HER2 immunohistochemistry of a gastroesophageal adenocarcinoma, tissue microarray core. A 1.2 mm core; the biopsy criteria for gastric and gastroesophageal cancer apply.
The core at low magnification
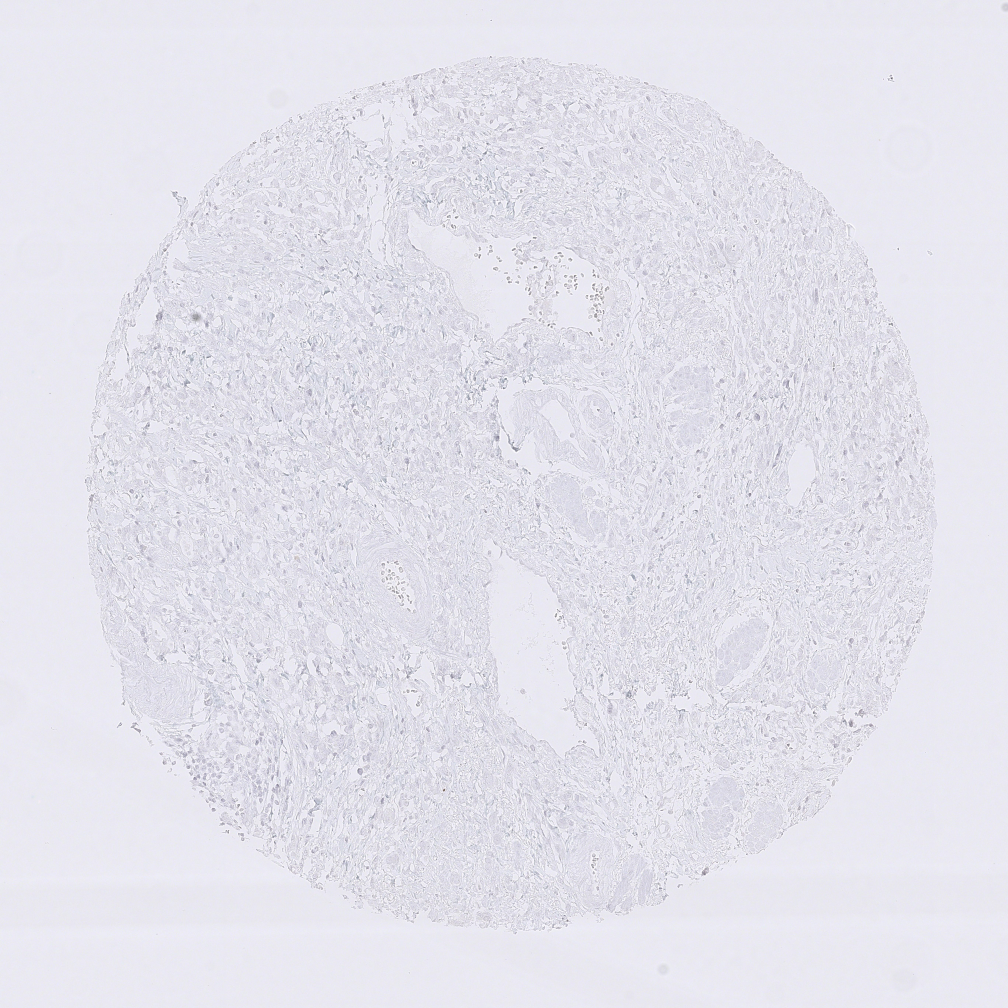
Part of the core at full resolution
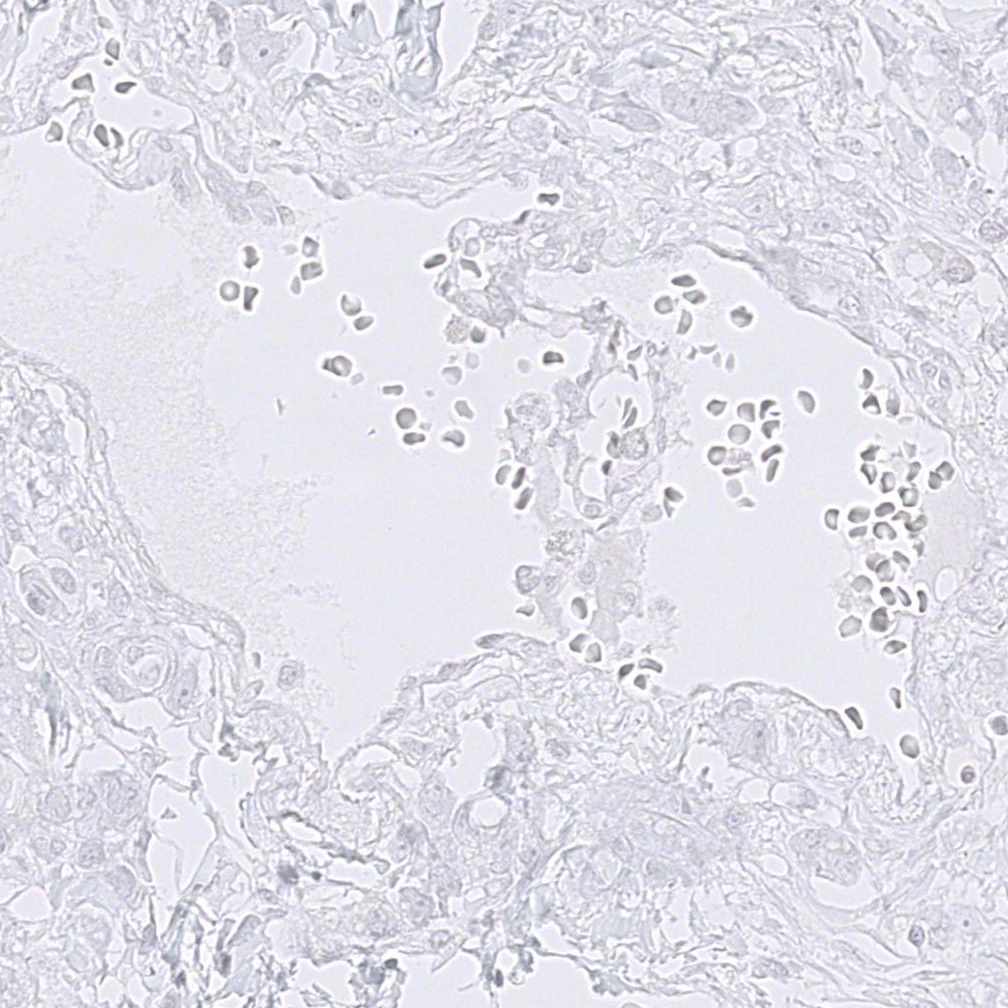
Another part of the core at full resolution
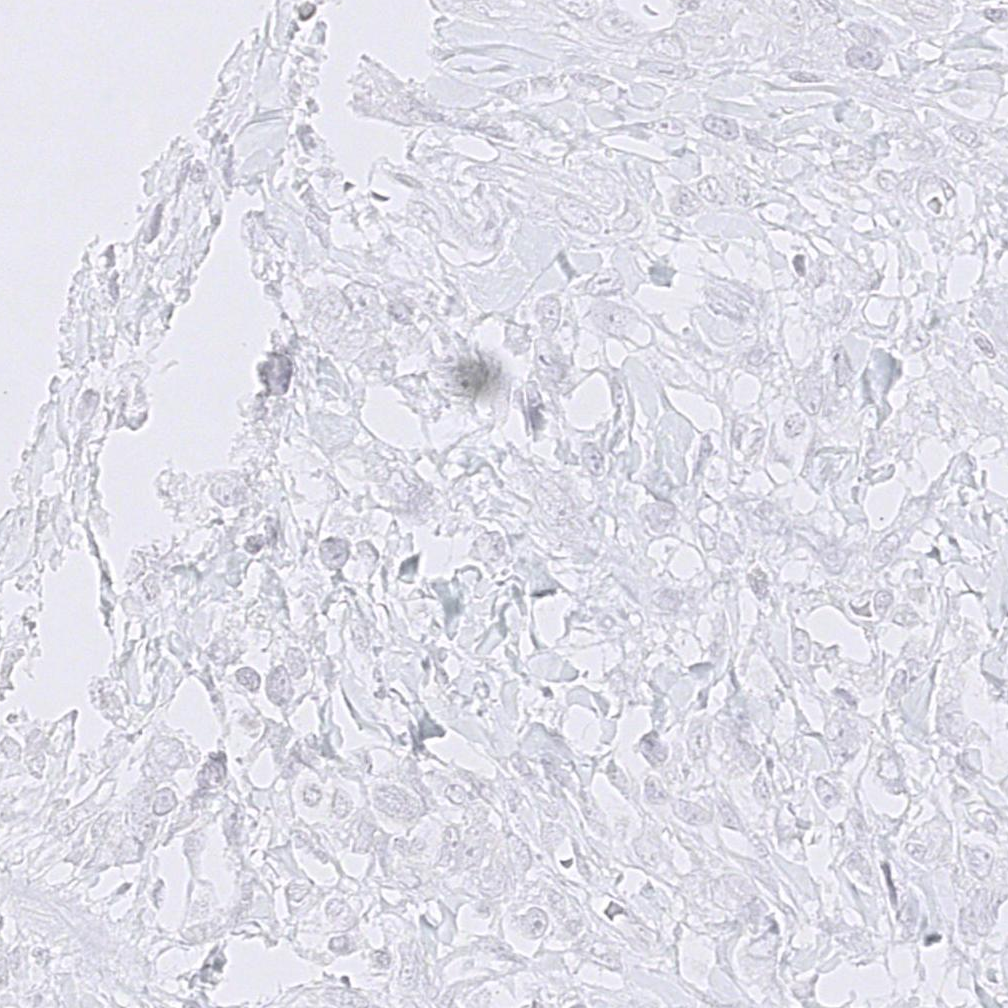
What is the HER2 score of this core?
HER2 score: 0, negative. This score means no group of 5 or more tumor cells with membrane staining.